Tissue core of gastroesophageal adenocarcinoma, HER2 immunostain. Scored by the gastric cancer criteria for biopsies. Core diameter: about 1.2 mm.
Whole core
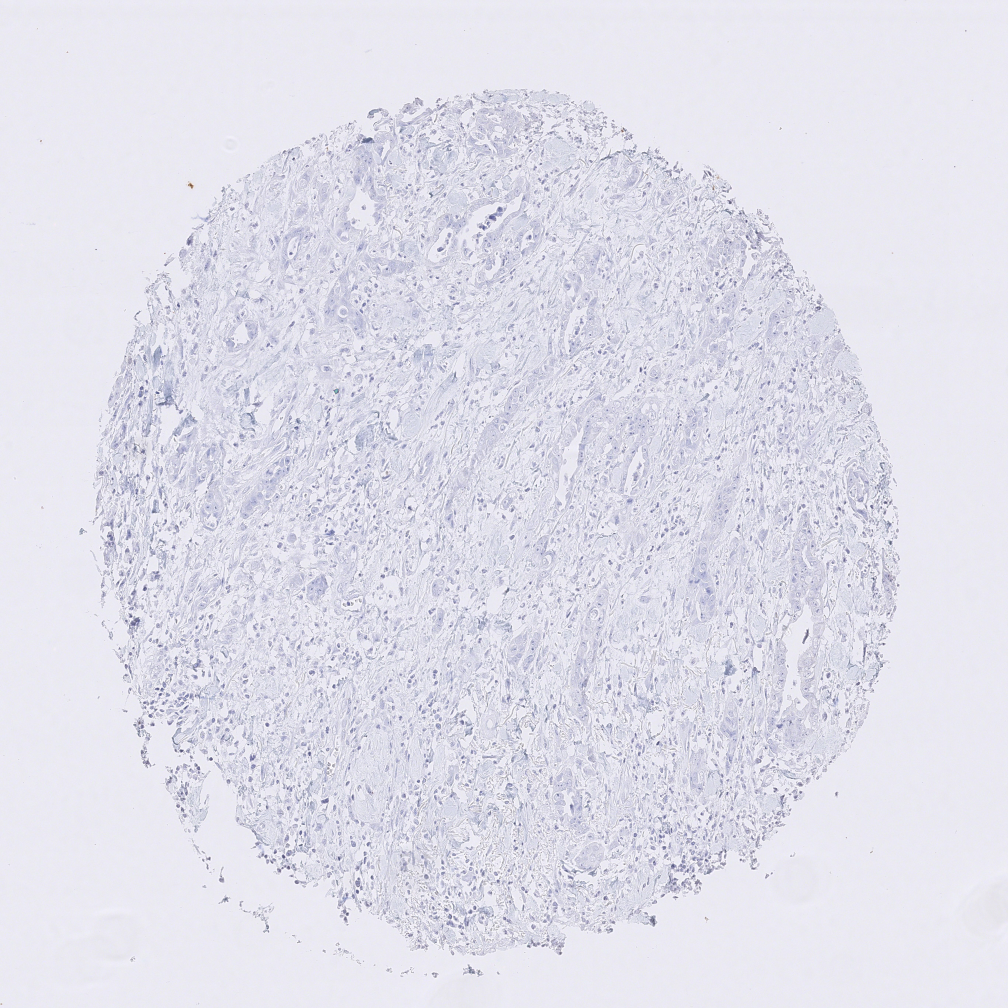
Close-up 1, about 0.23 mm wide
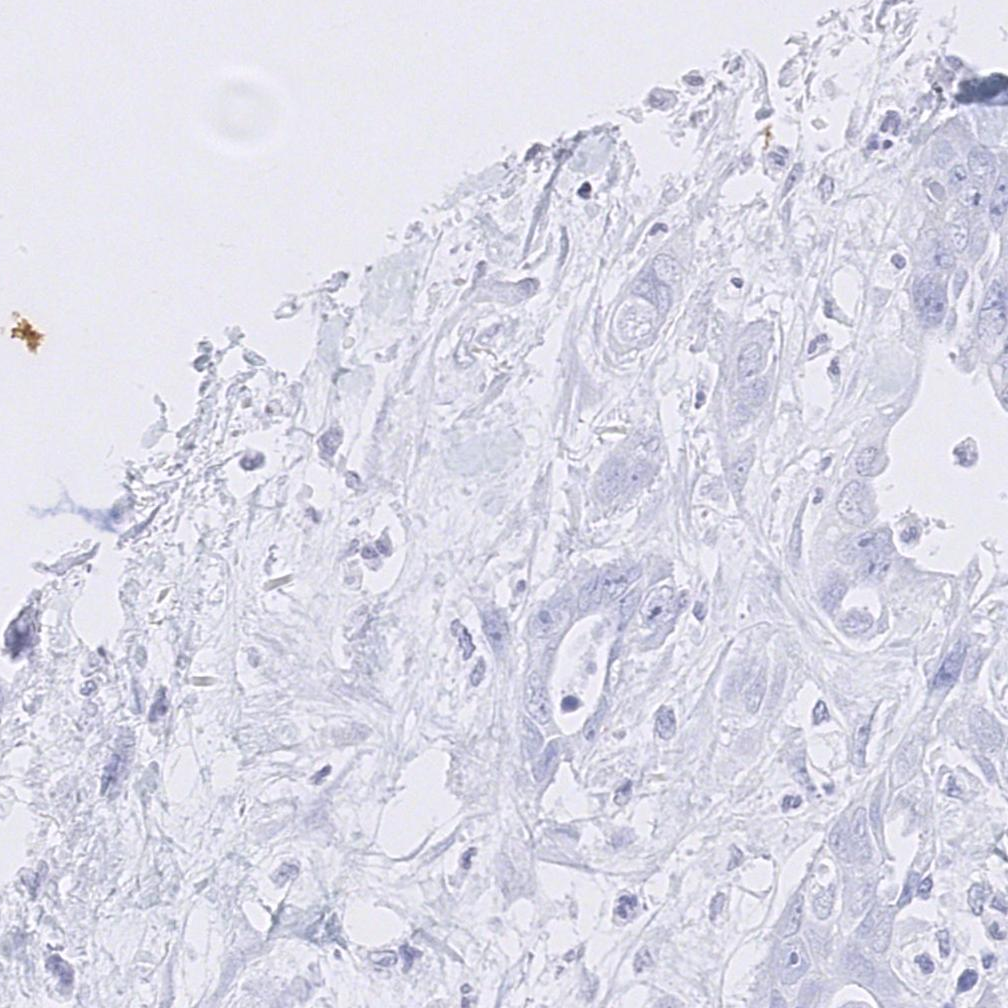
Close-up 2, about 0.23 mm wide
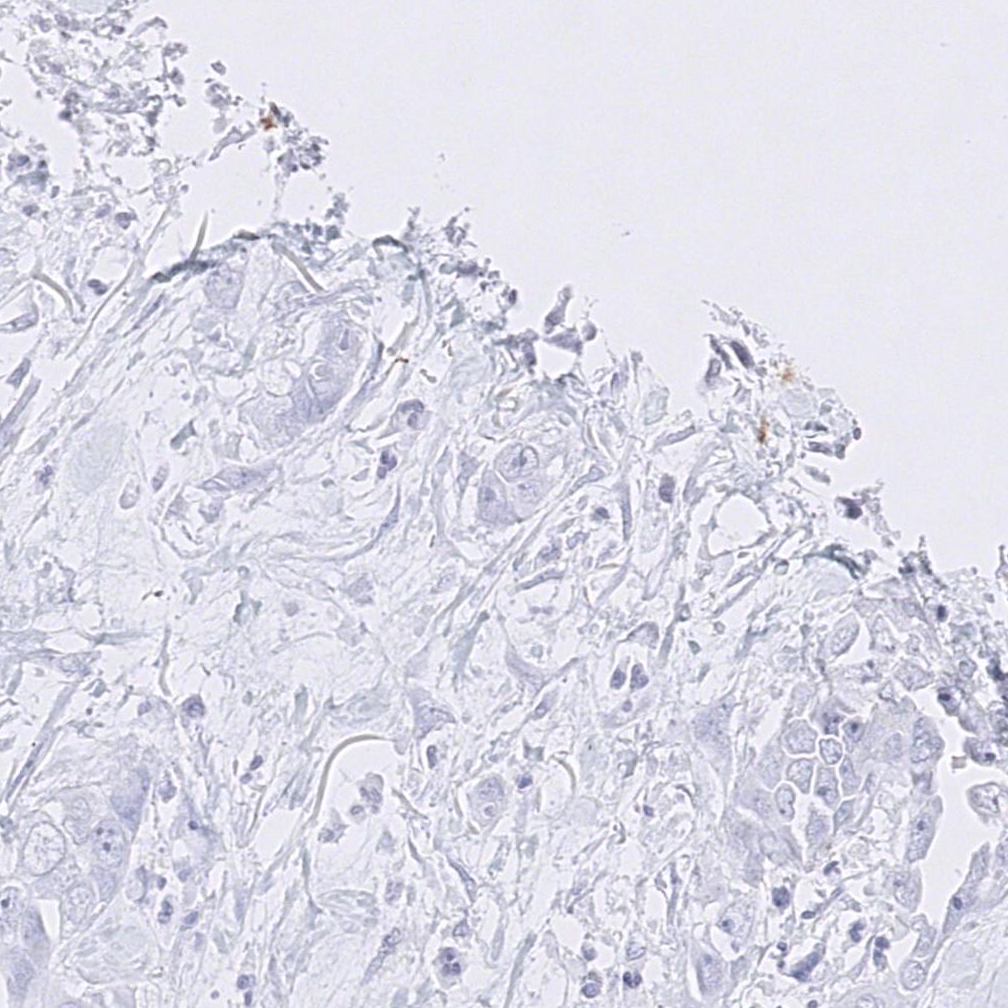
Score 0, which is negative.